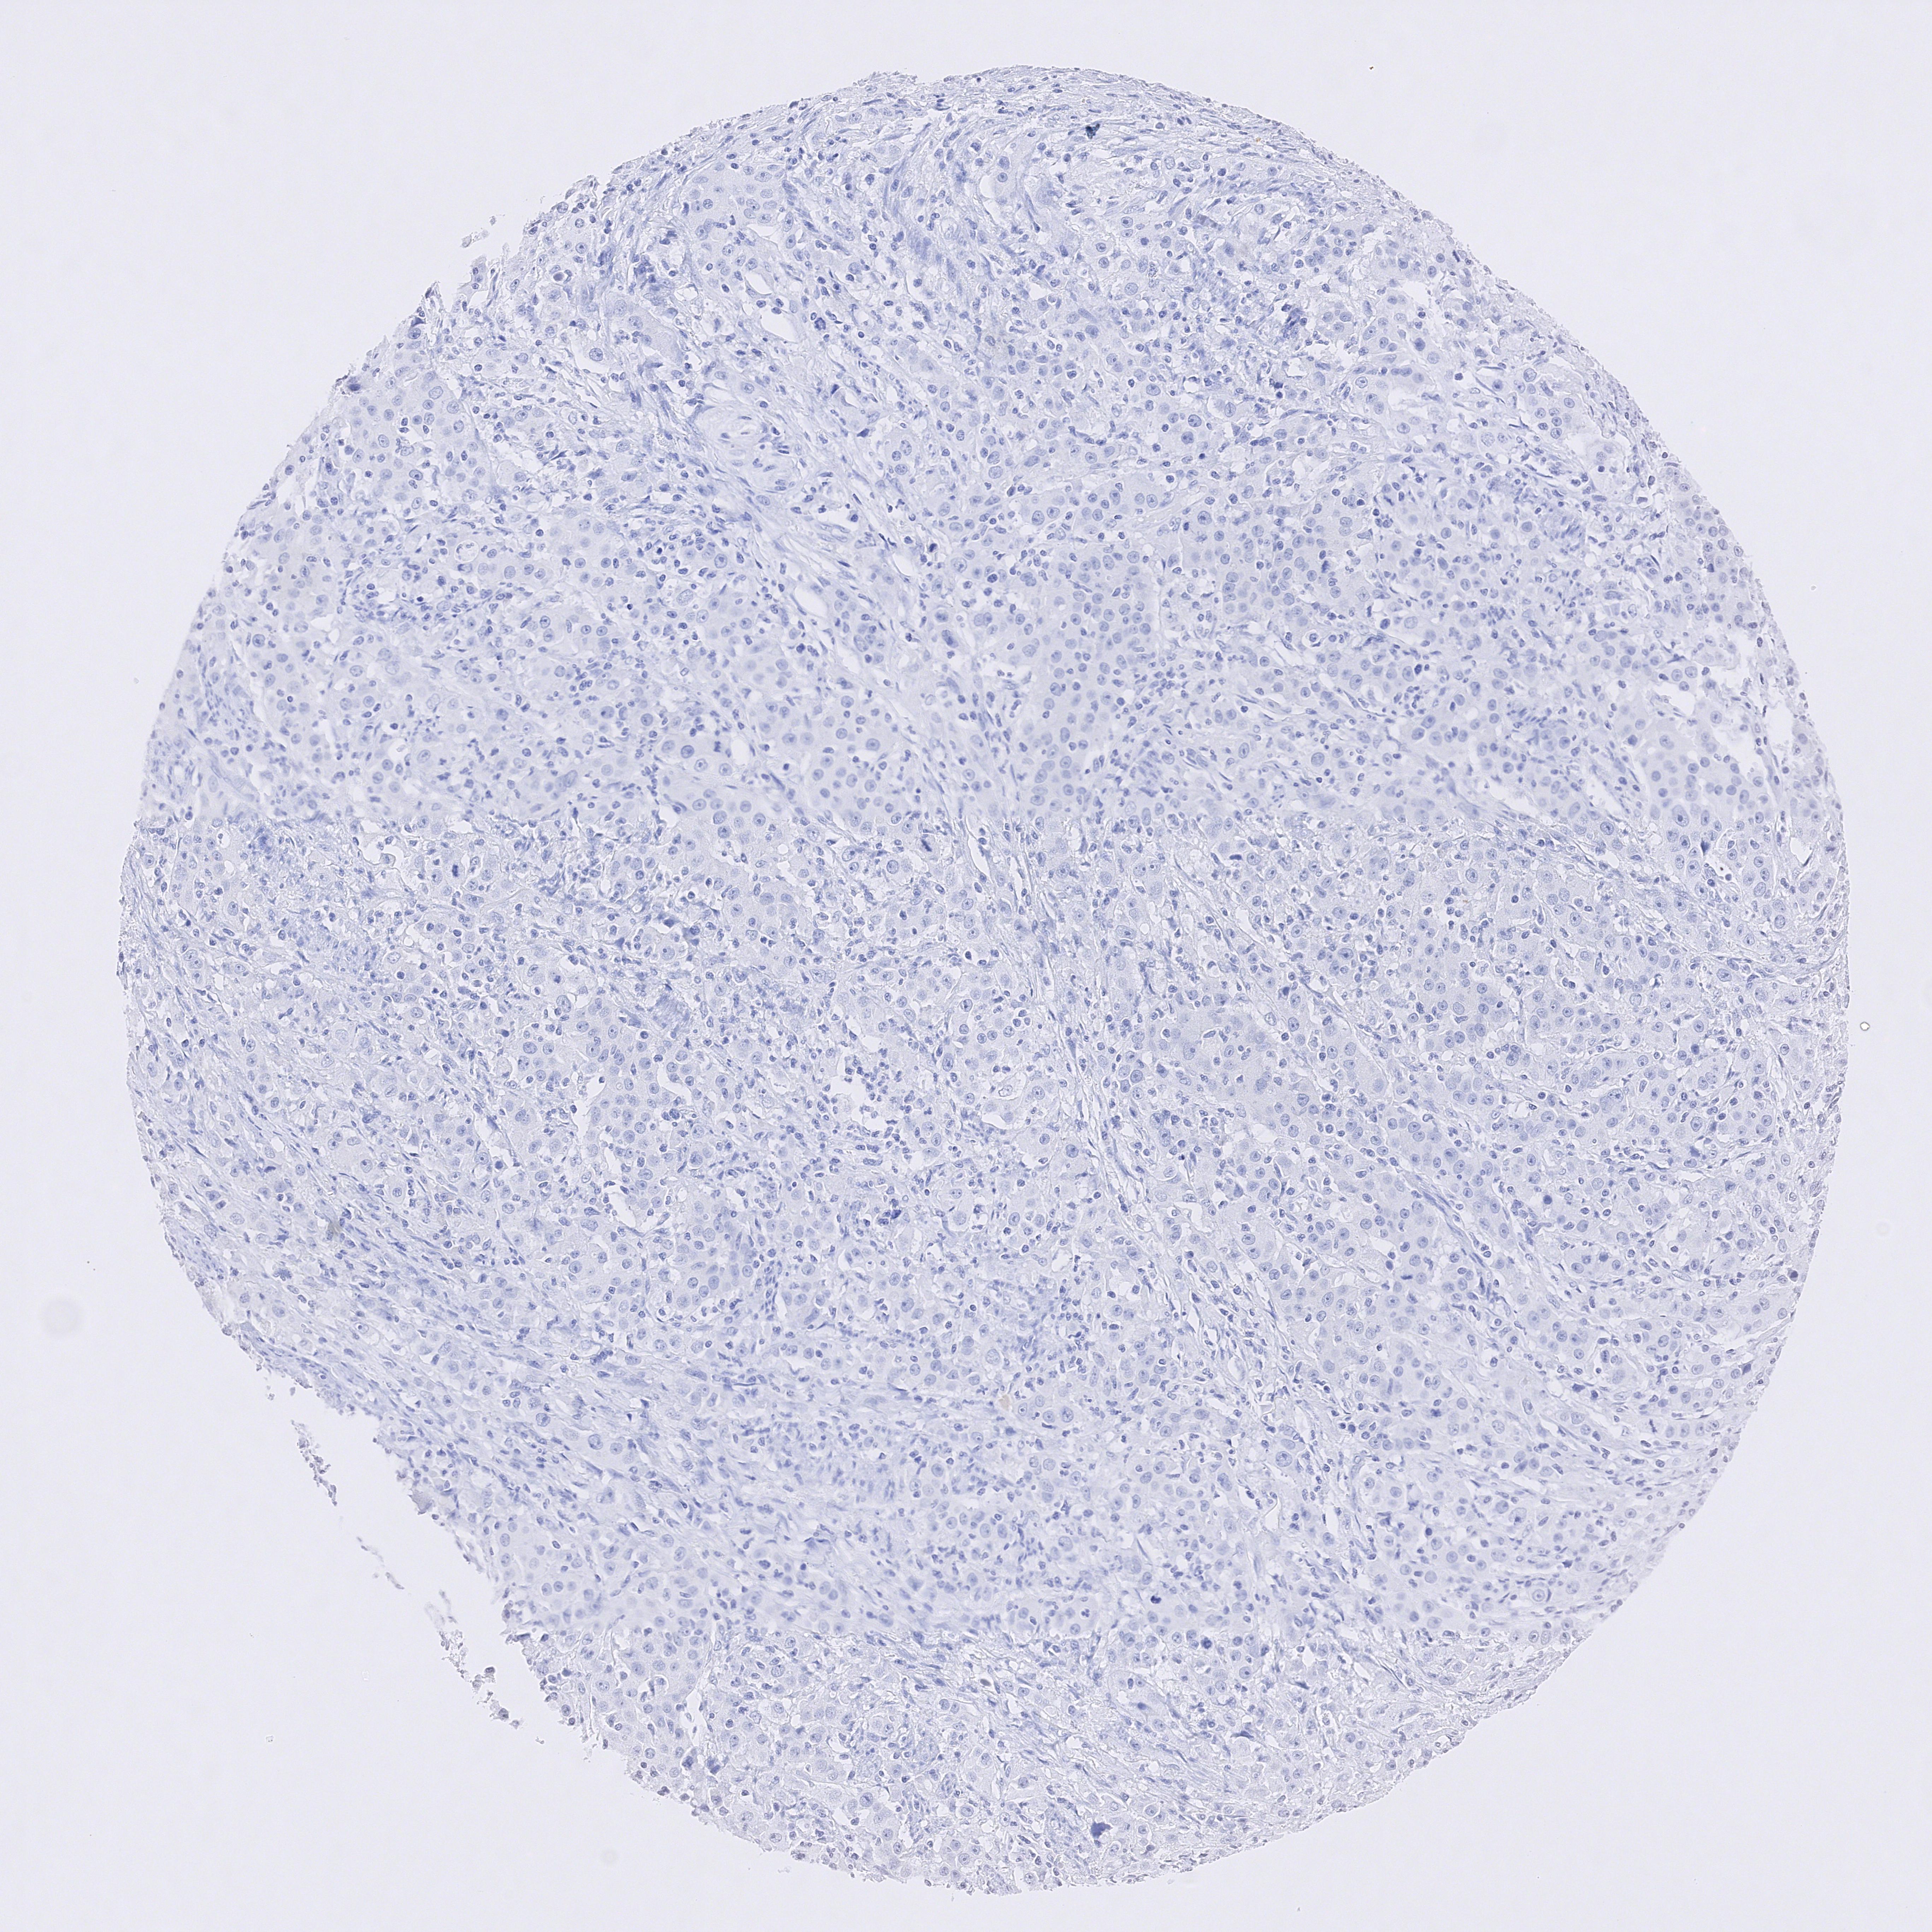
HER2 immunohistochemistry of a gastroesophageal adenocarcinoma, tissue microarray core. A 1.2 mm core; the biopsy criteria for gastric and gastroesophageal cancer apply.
{"her2_score": "0", "interpretation": "negative"}